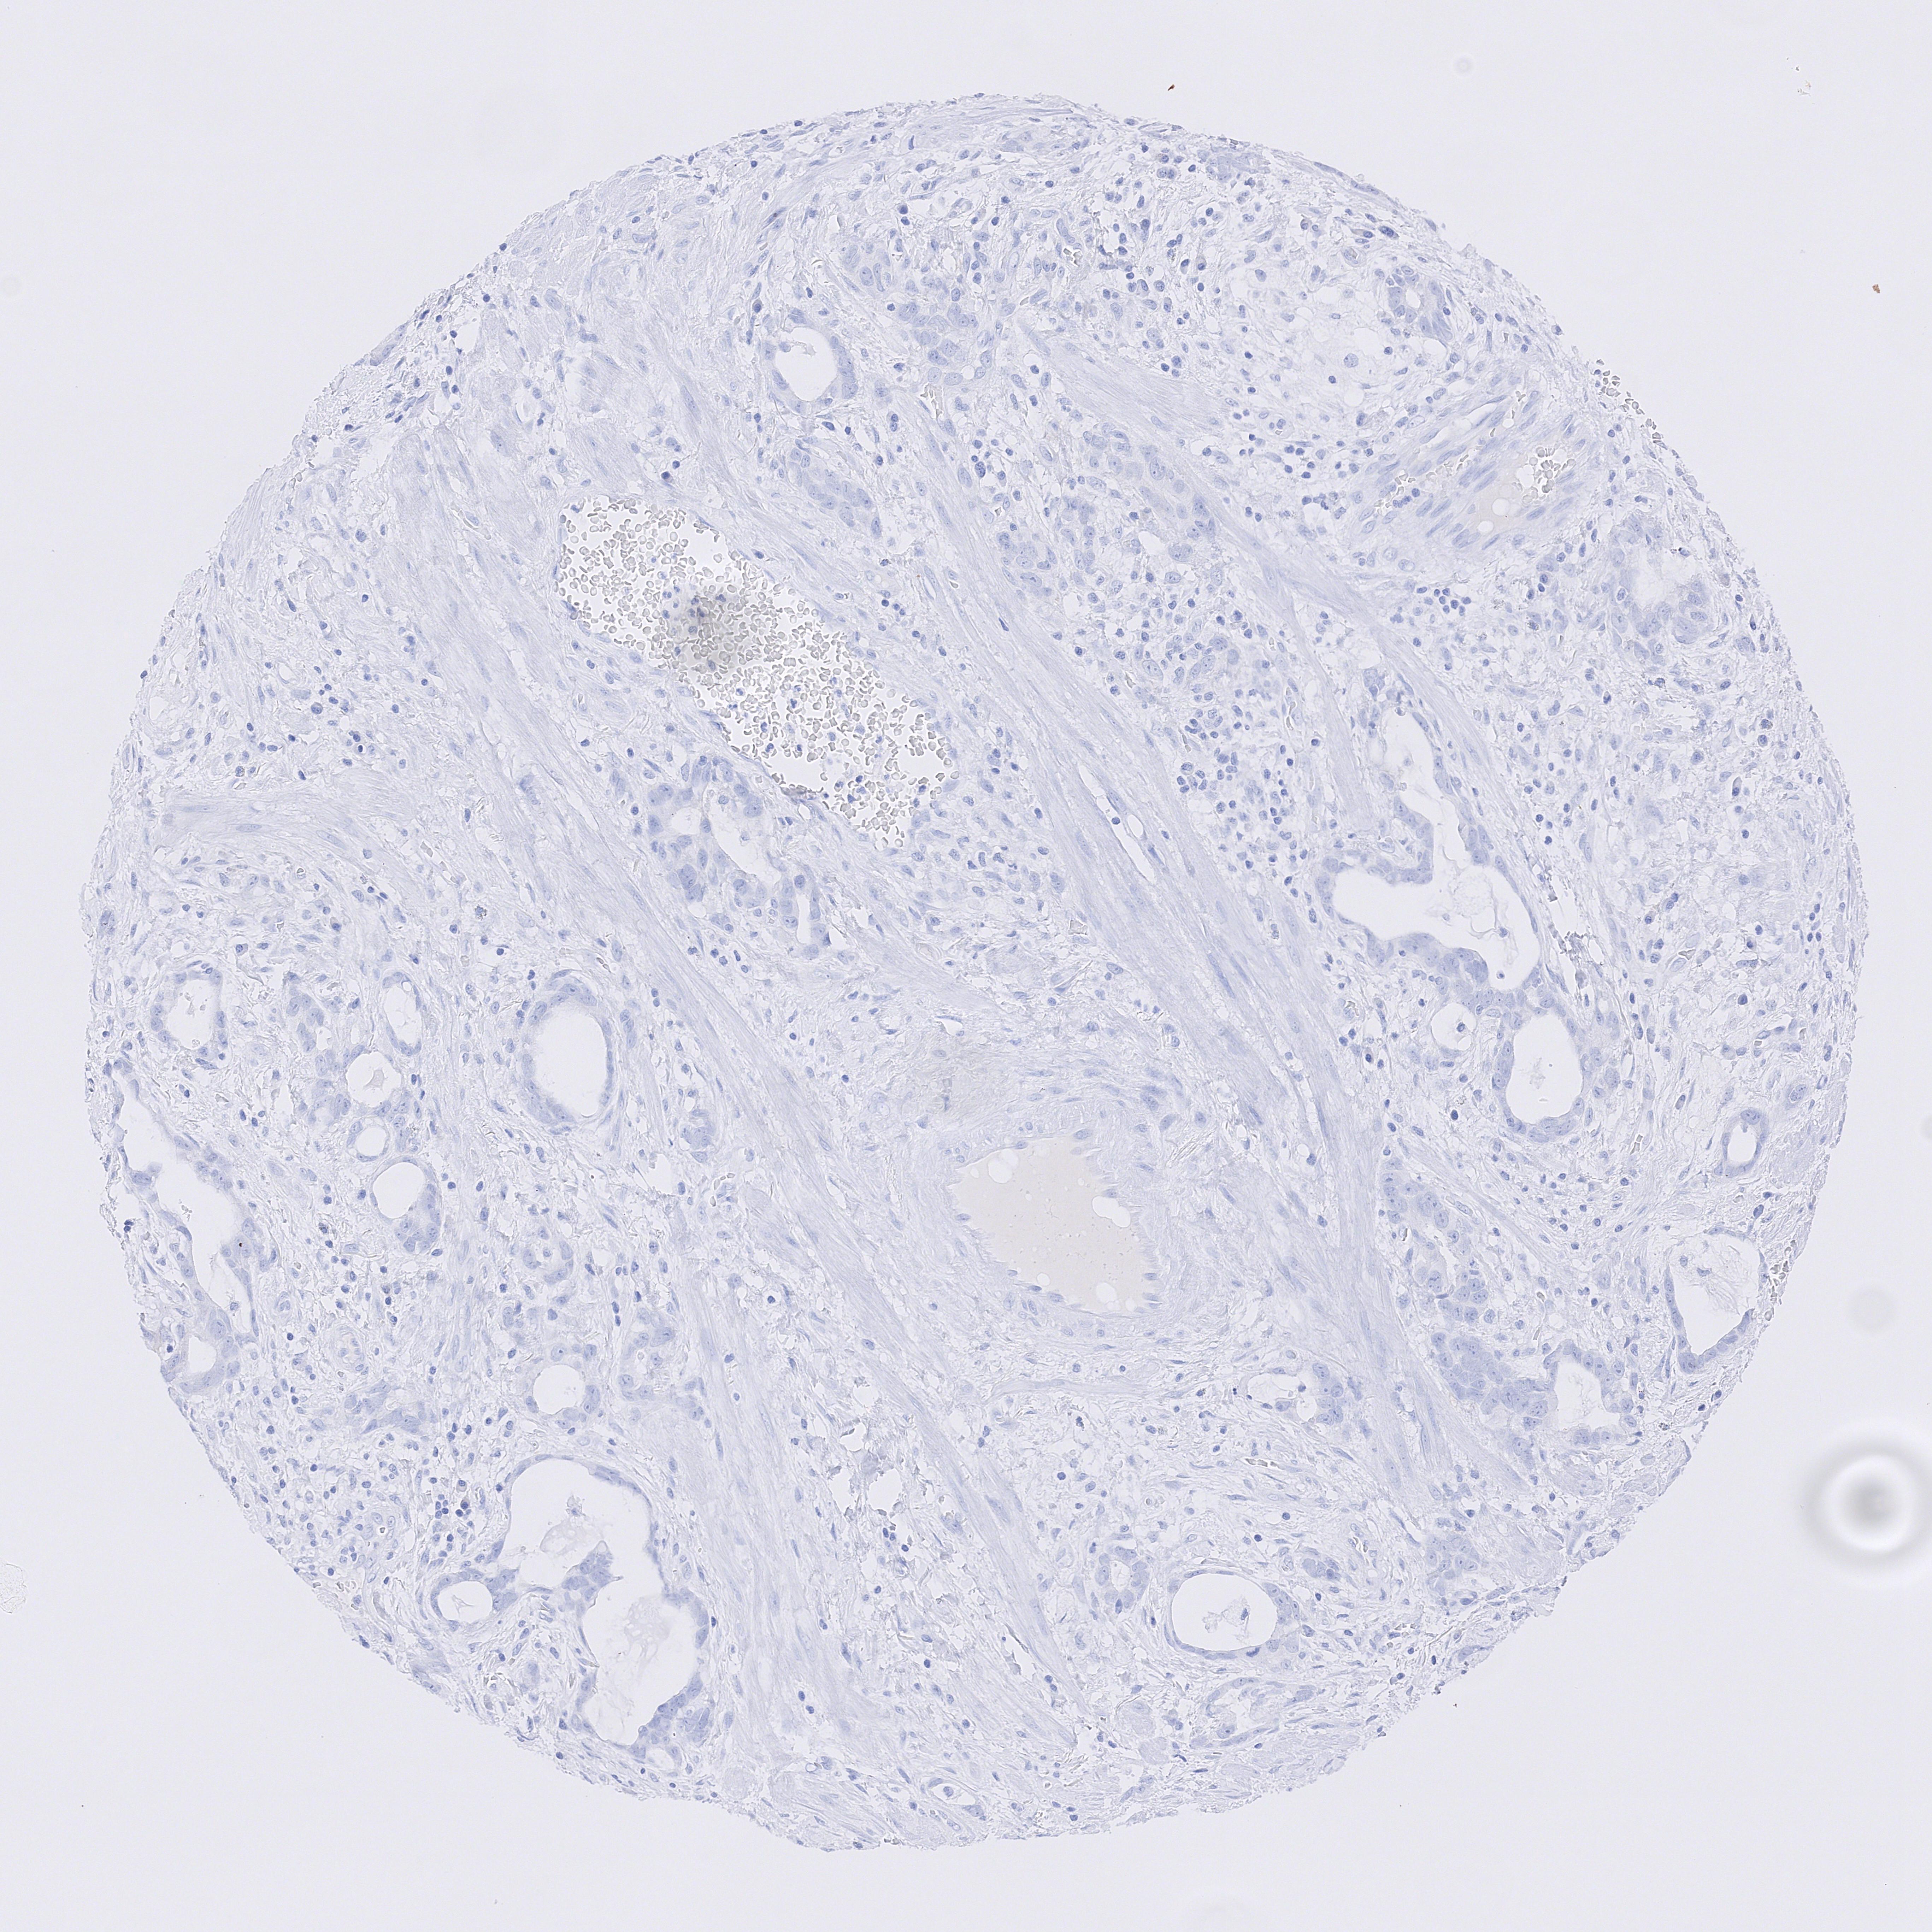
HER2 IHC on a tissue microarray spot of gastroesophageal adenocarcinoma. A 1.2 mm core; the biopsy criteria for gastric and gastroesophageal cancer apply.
HER2 score: 0
Interpretation: negative